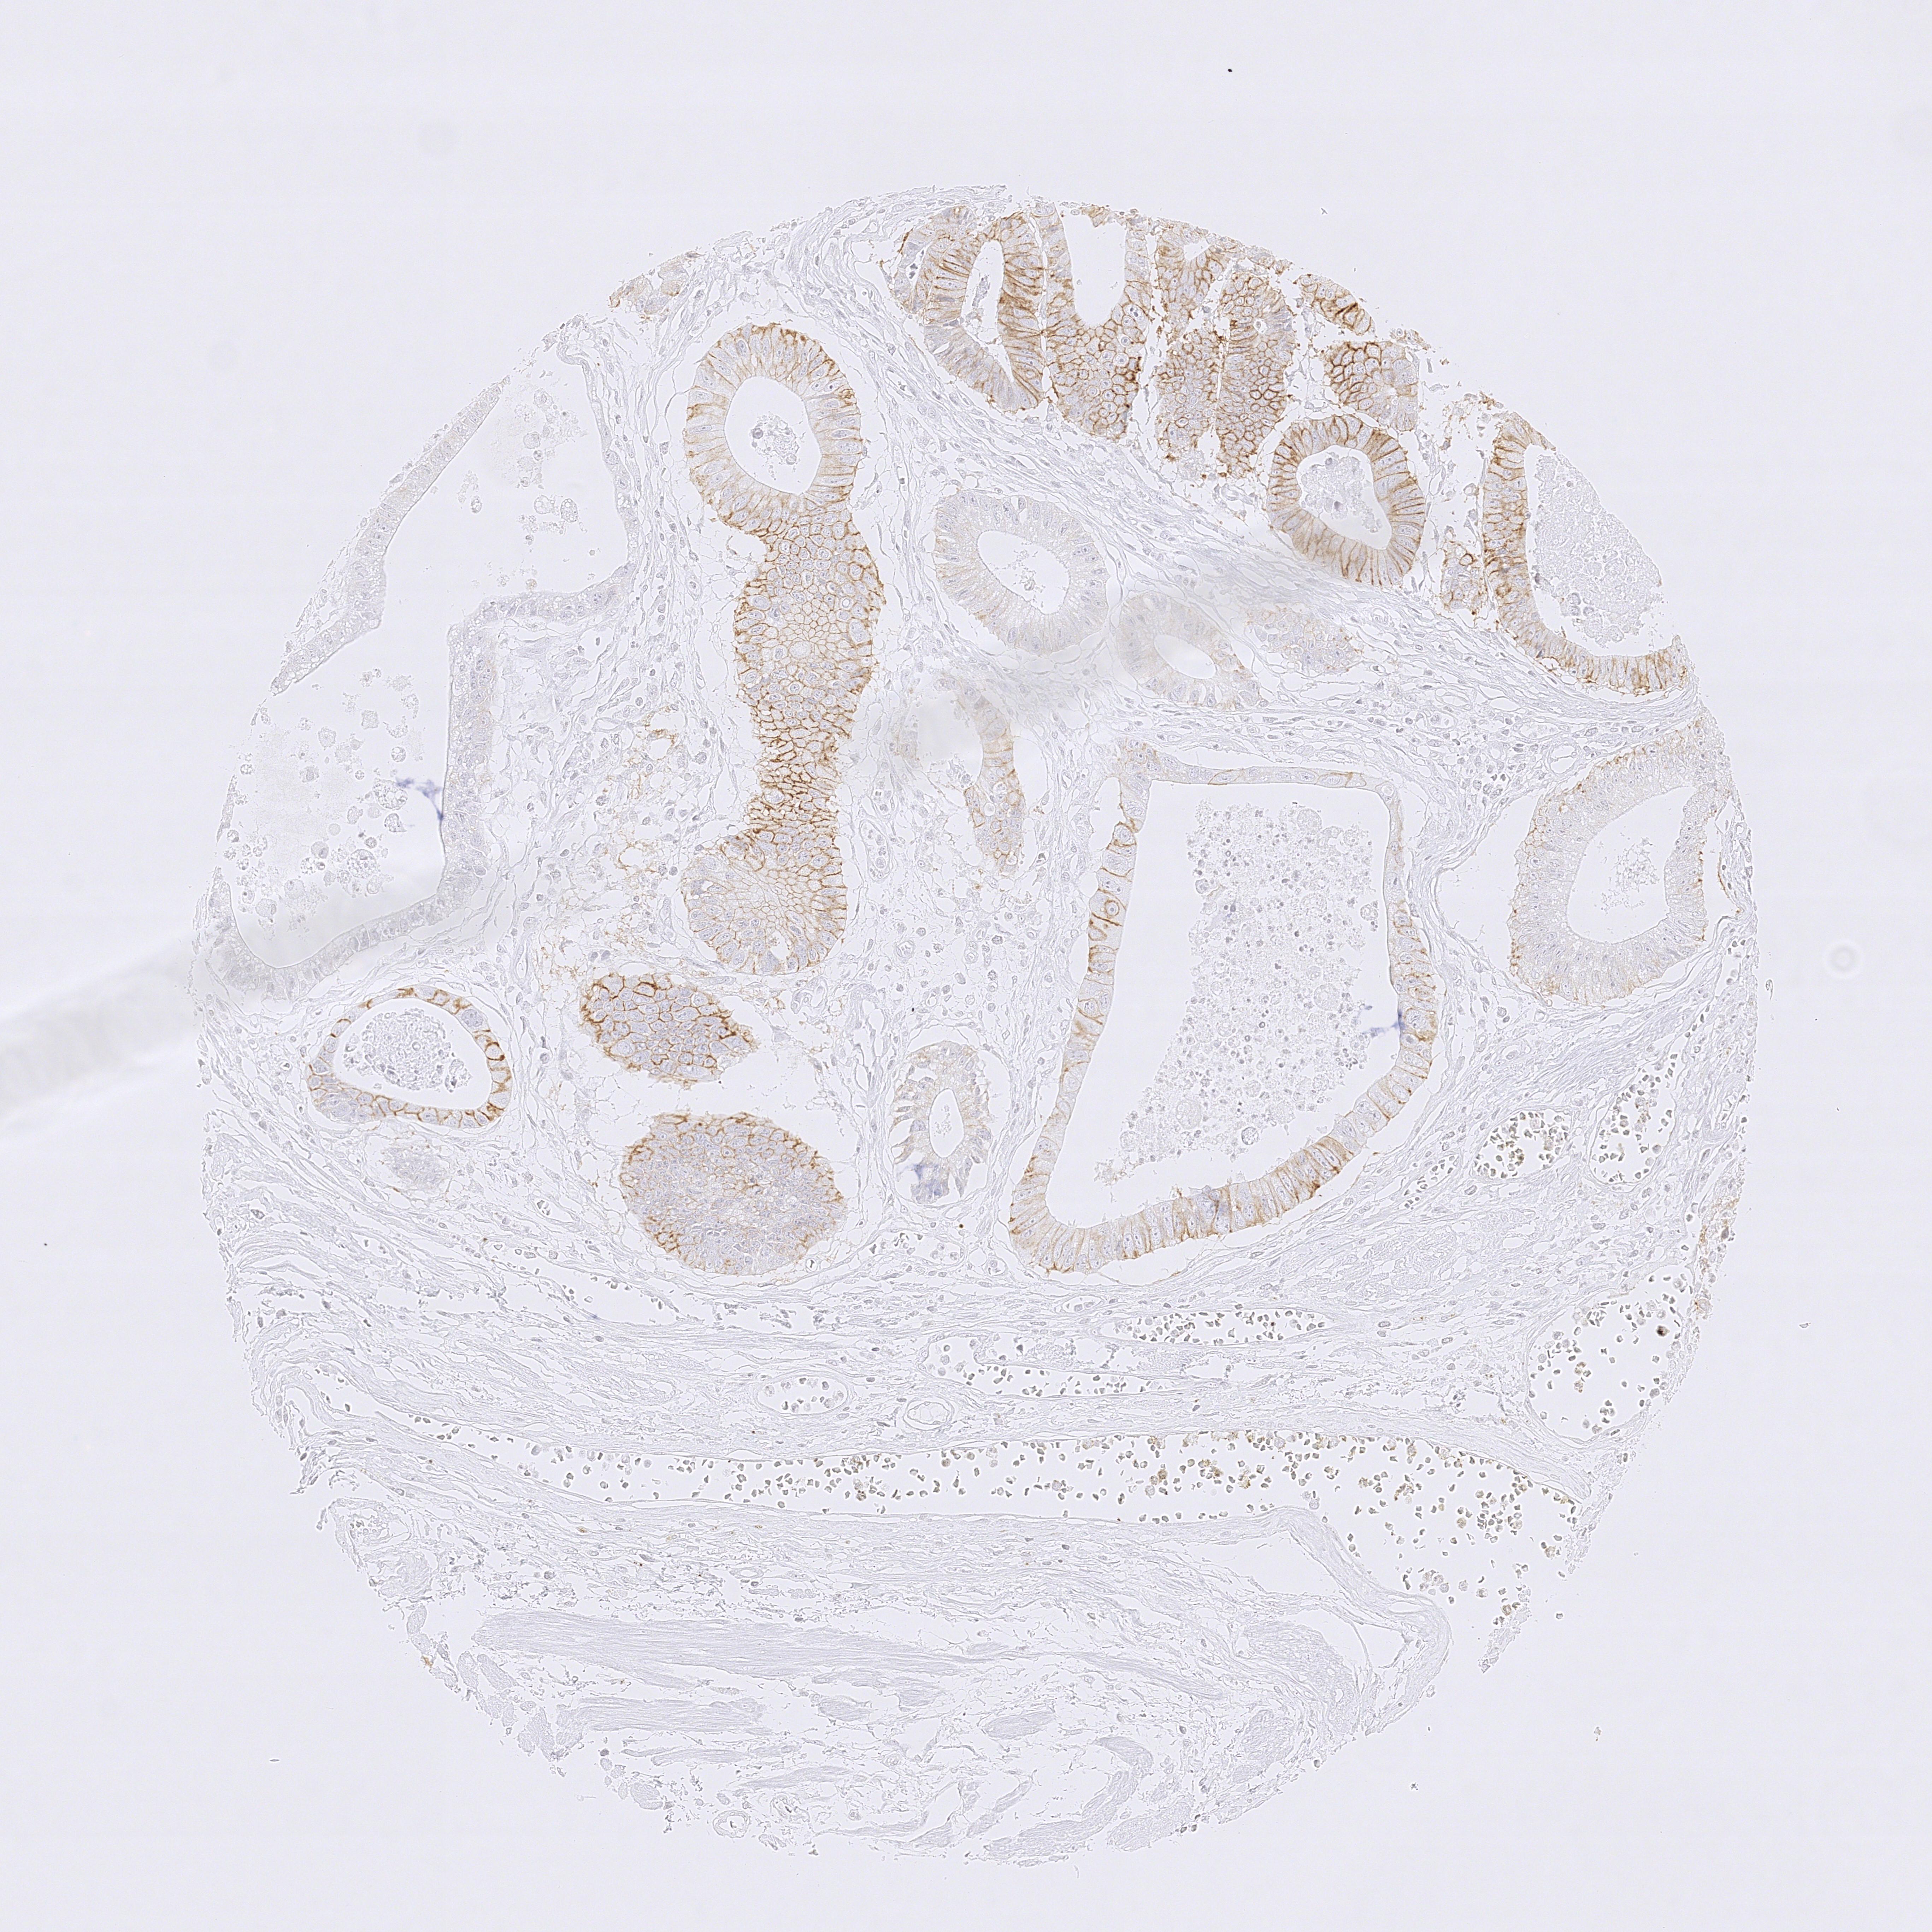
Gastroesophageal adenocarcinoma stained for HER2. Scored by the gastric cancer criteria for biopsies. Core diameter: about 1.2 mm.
HER2 score: 2+
Interpretation: equivocal. In situ hybridization is needed.
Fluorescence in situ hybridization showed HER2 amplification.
The final HER2 status is positive.